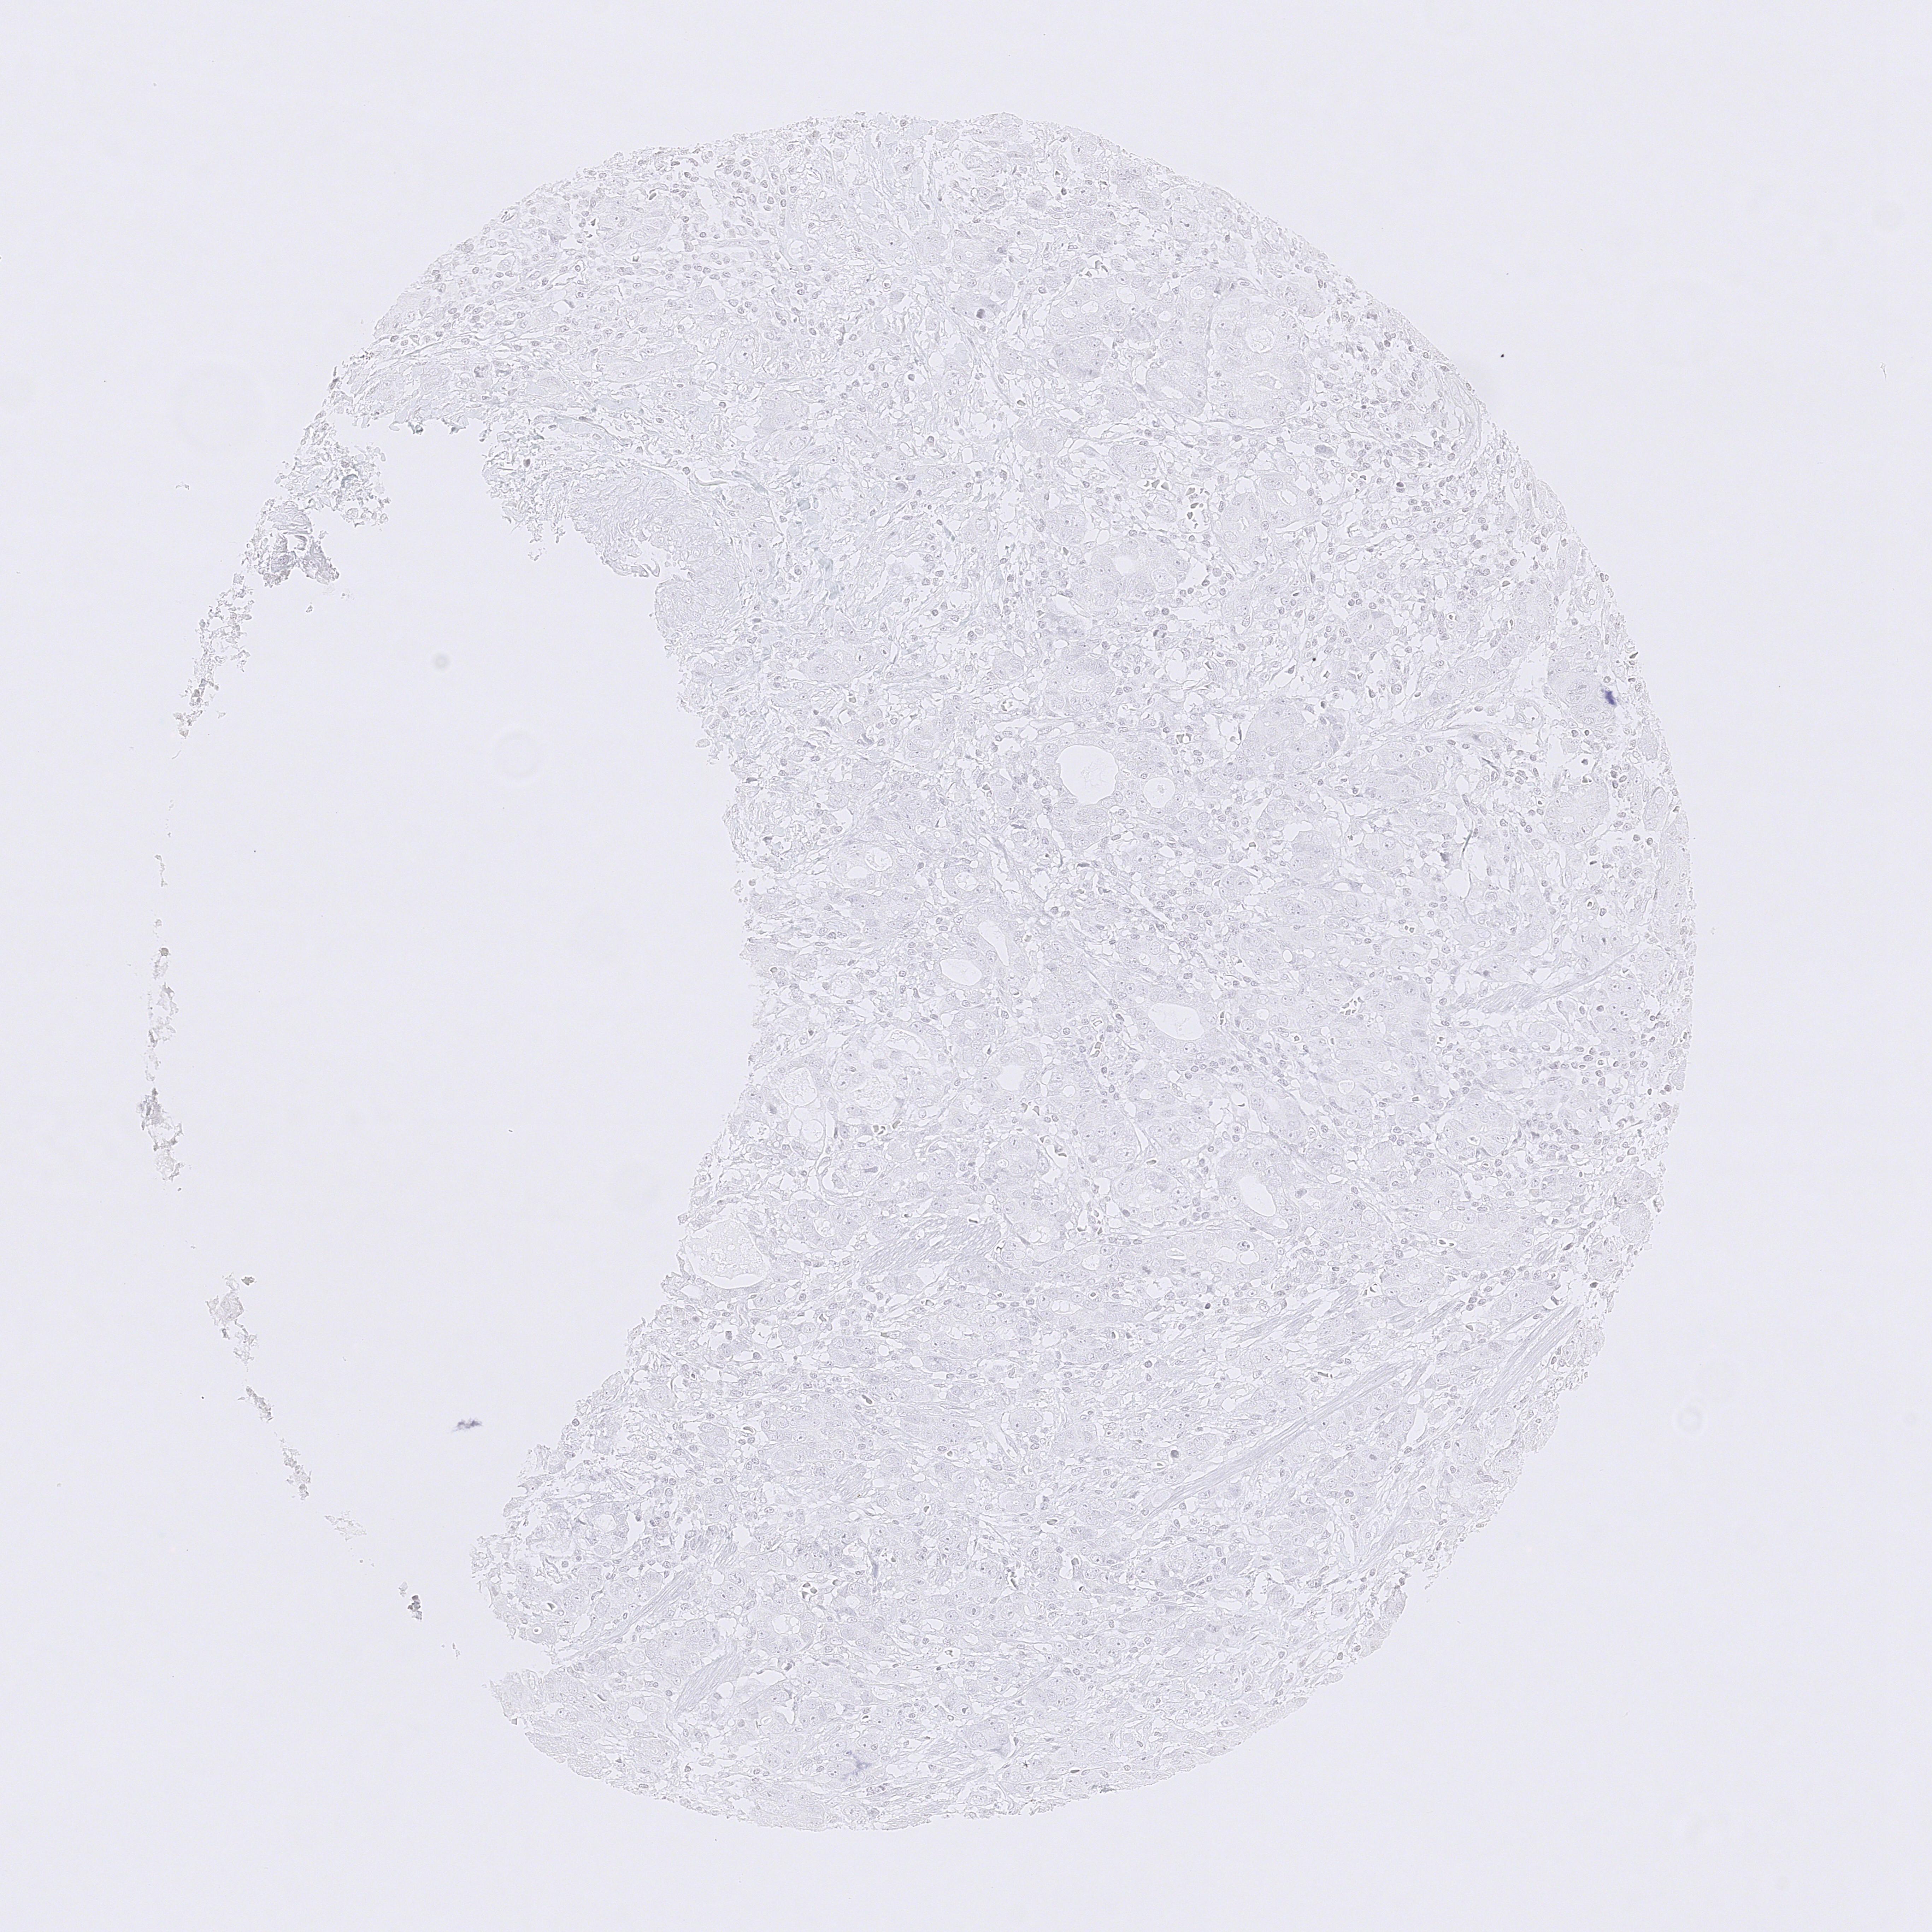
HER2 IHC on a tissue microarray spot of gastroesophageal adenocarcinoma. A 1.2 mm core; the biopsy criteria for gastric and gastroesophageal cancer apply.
HER2 score: 0
Interpretation: negative